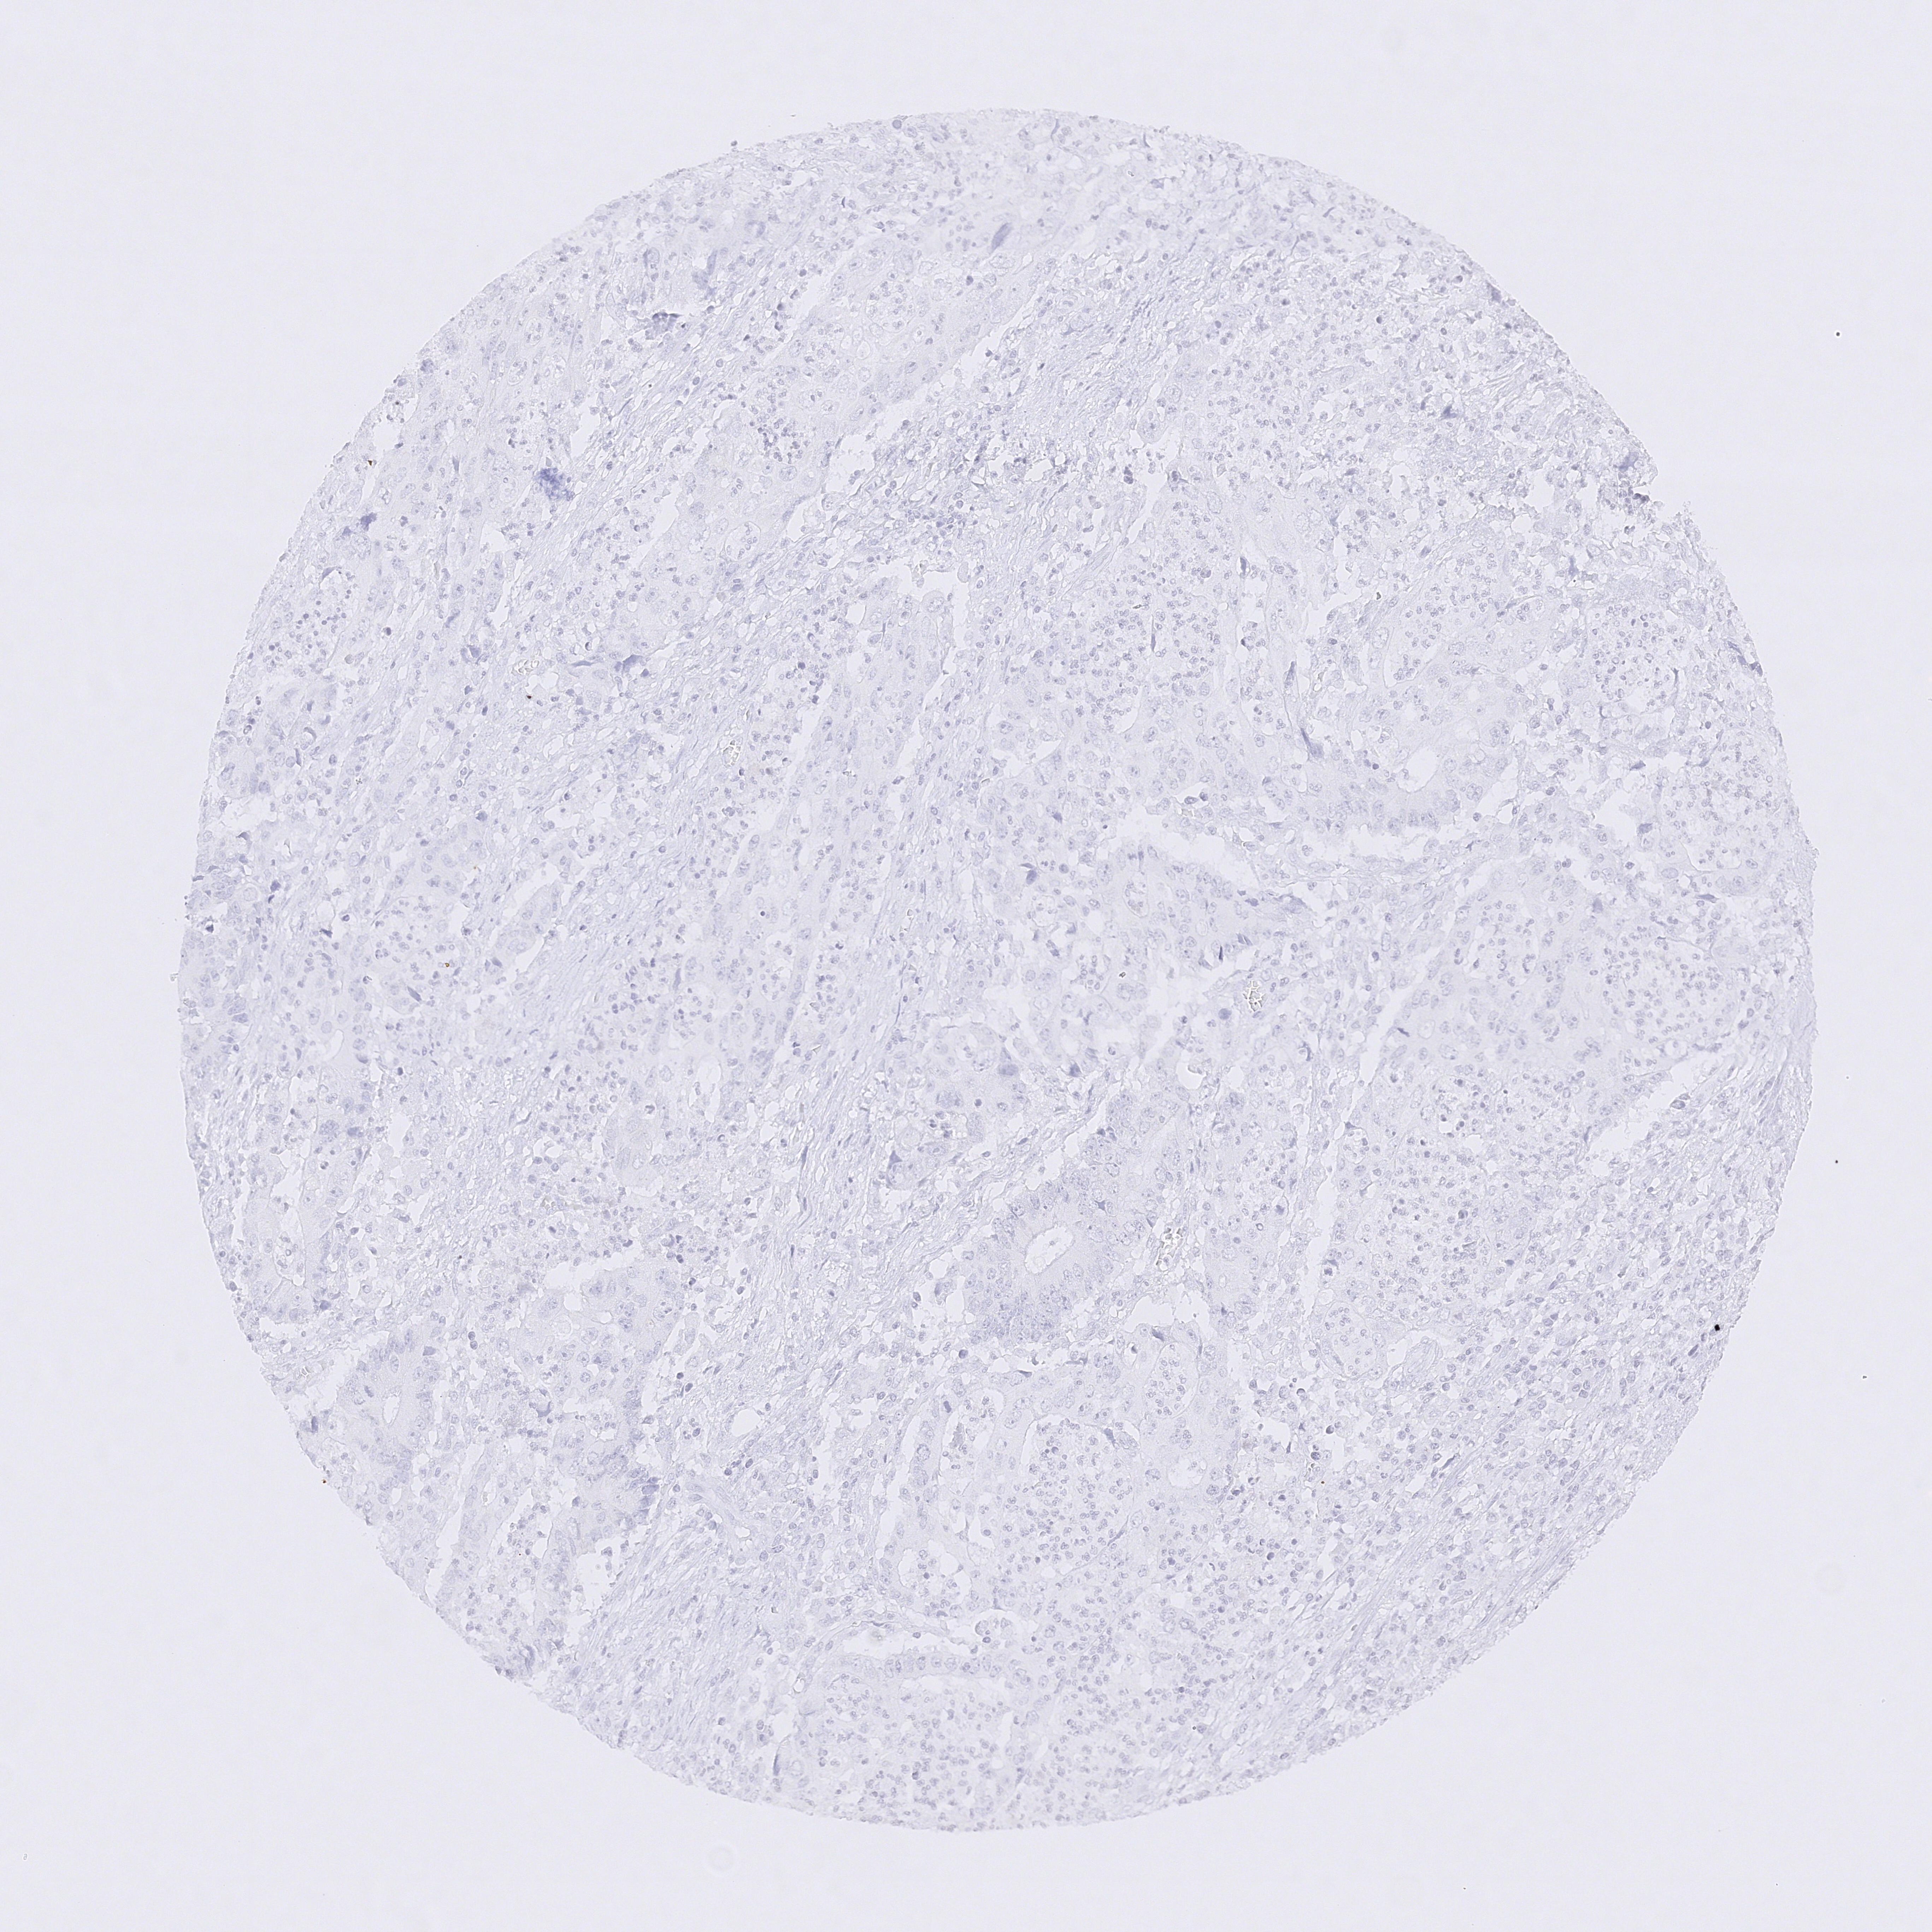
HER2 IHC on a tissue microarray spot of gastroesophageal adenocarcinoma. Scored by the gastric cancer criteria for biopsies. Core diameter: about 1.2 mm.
Negative for HER2 by immunohistochemistry (score 0).